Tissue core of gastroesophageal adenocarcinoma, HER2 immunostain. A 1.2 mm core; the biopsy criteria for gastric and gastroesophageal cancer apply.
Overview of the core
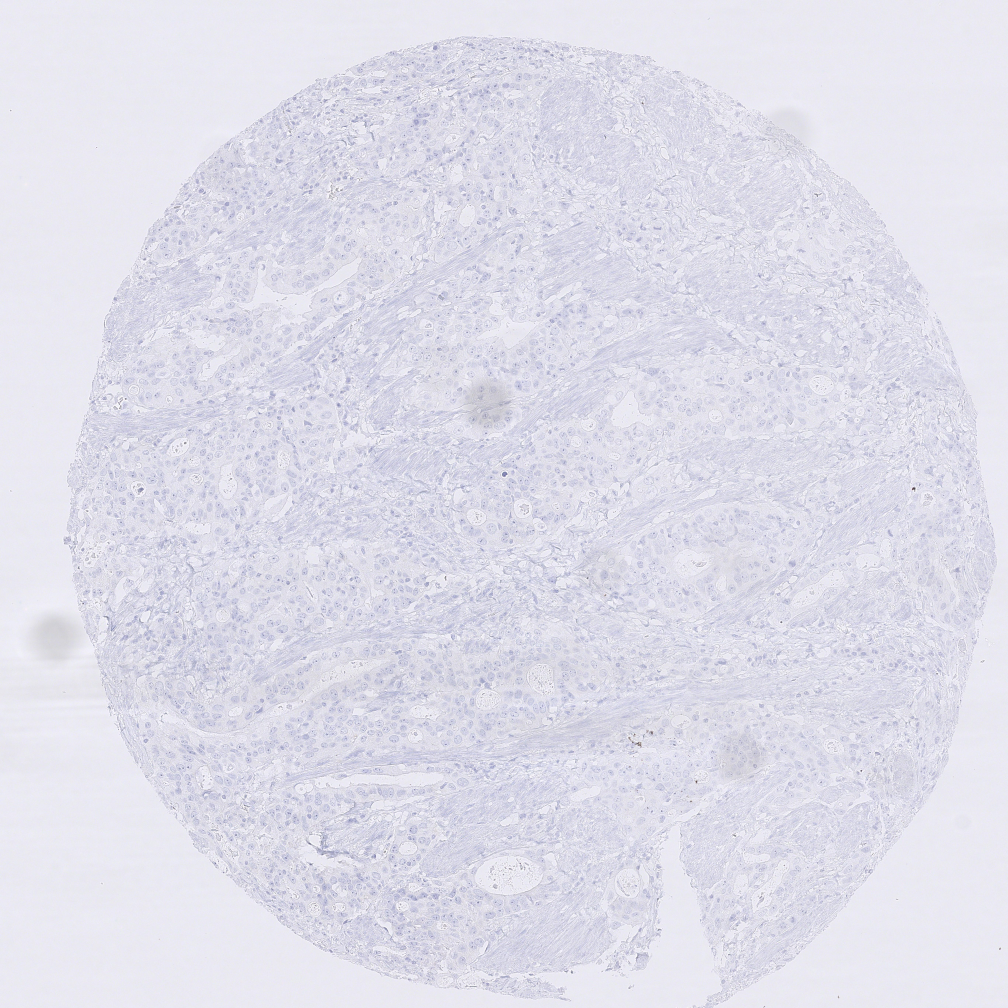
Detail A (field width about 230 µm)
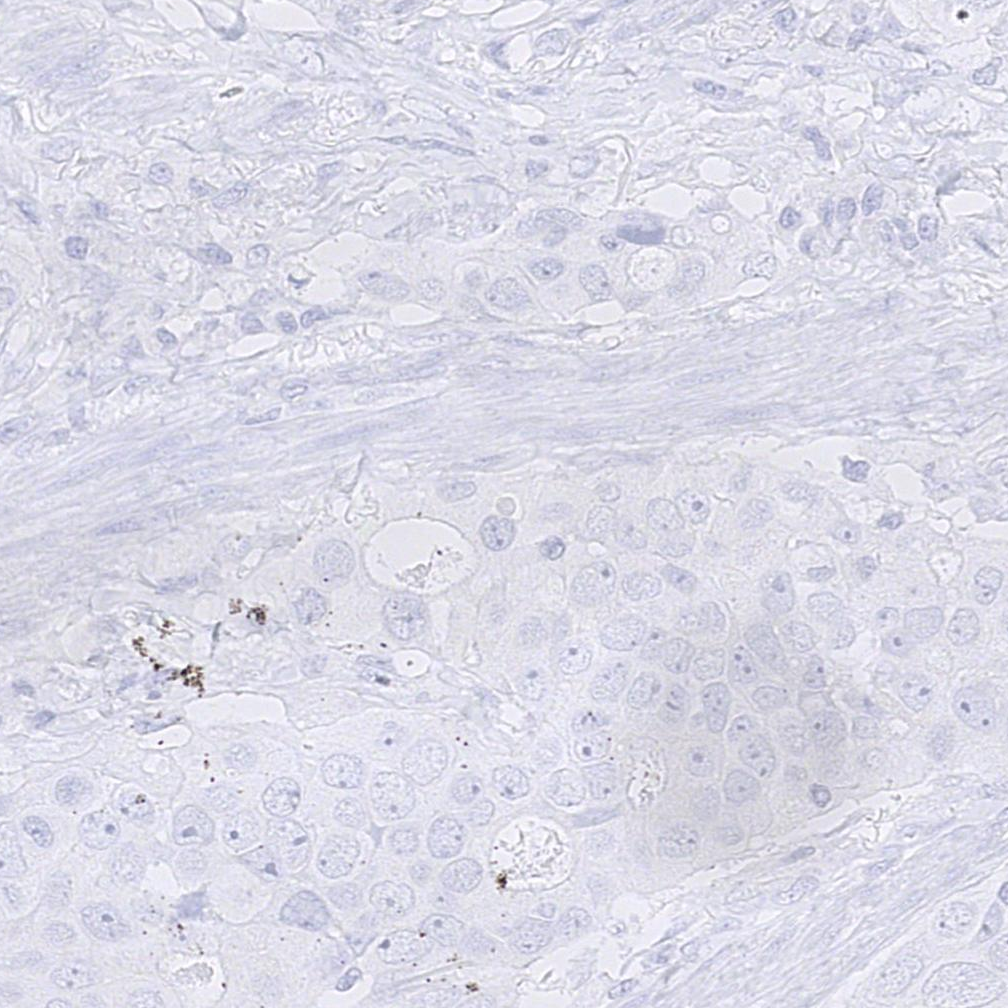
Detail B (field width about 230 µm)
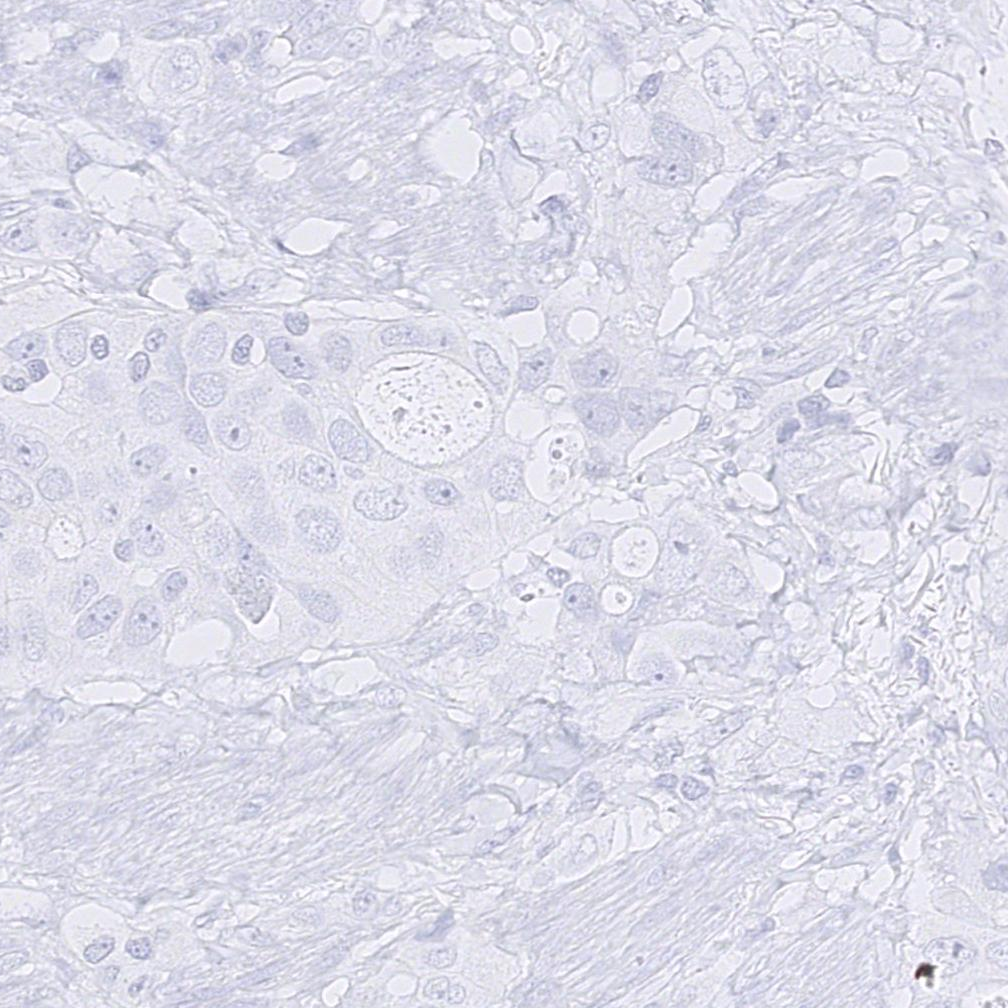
{"her2_score": "0", "interpretation": "negative"}